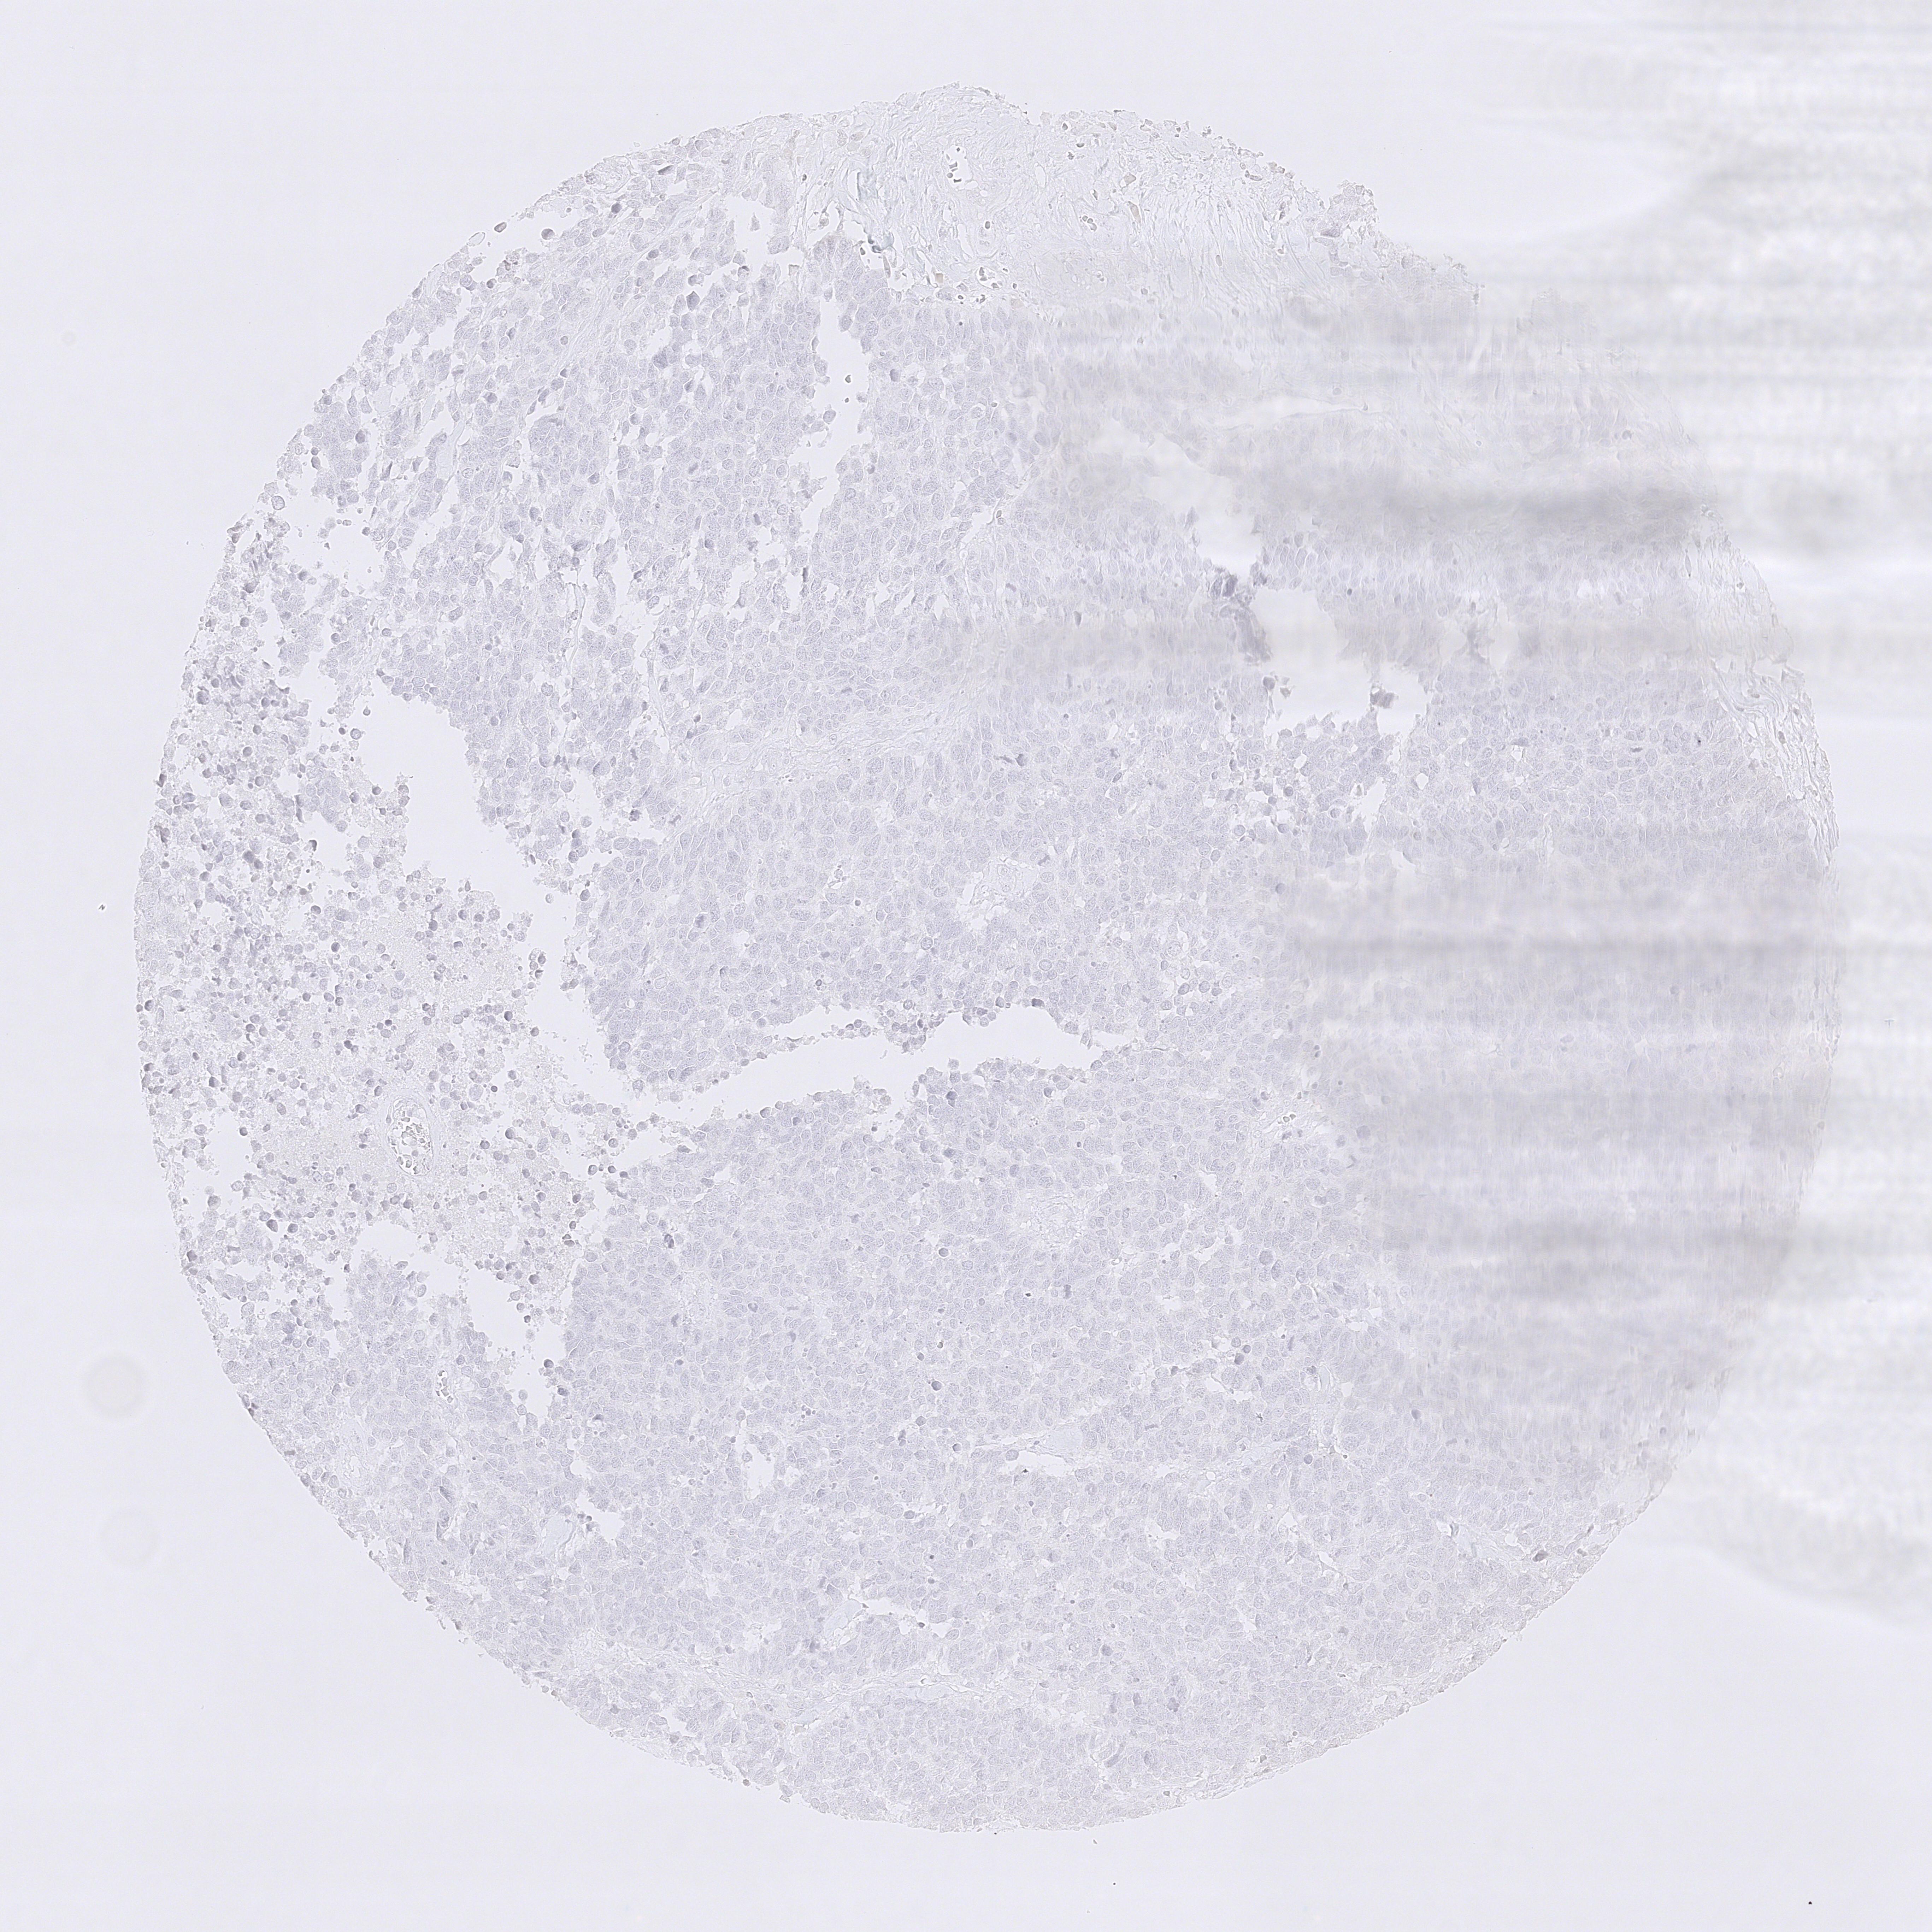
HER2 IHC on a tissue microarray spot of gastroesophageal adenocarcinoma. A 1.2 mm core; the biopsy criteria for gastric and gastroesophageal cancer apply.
IHC score 0, negative.